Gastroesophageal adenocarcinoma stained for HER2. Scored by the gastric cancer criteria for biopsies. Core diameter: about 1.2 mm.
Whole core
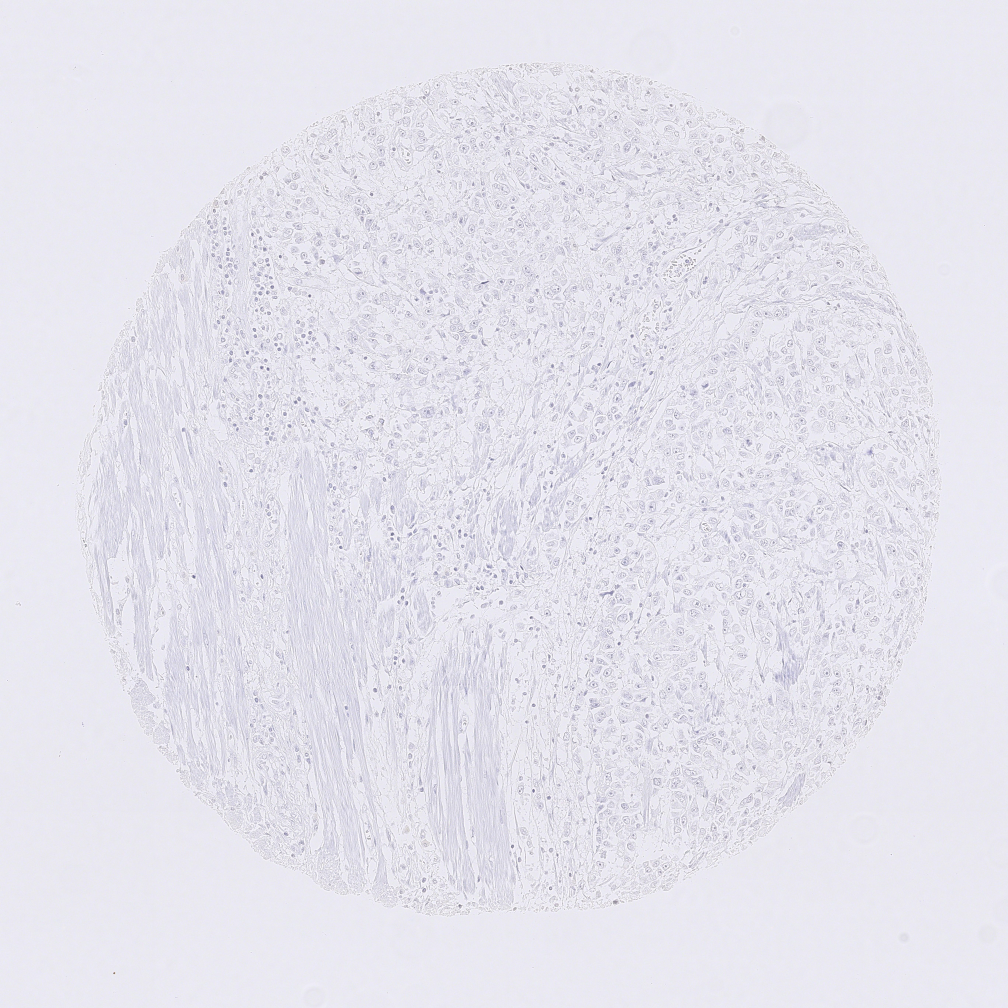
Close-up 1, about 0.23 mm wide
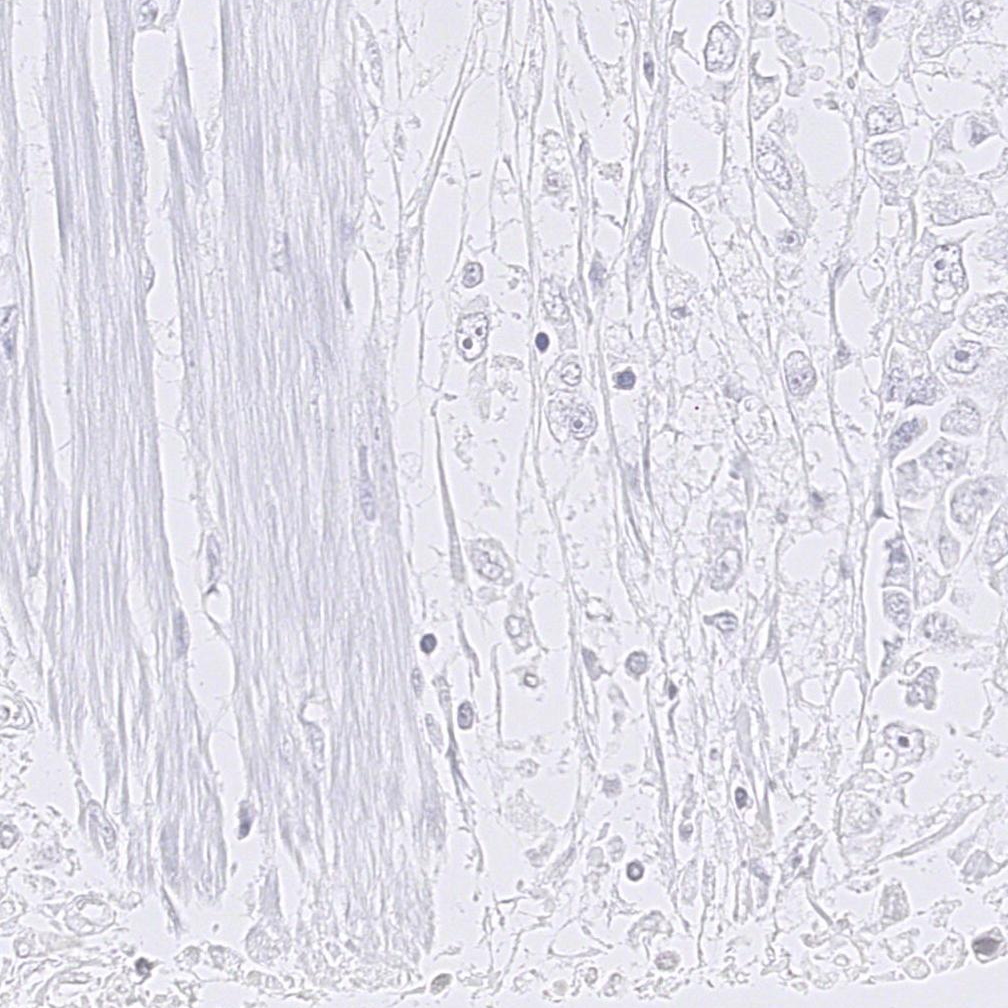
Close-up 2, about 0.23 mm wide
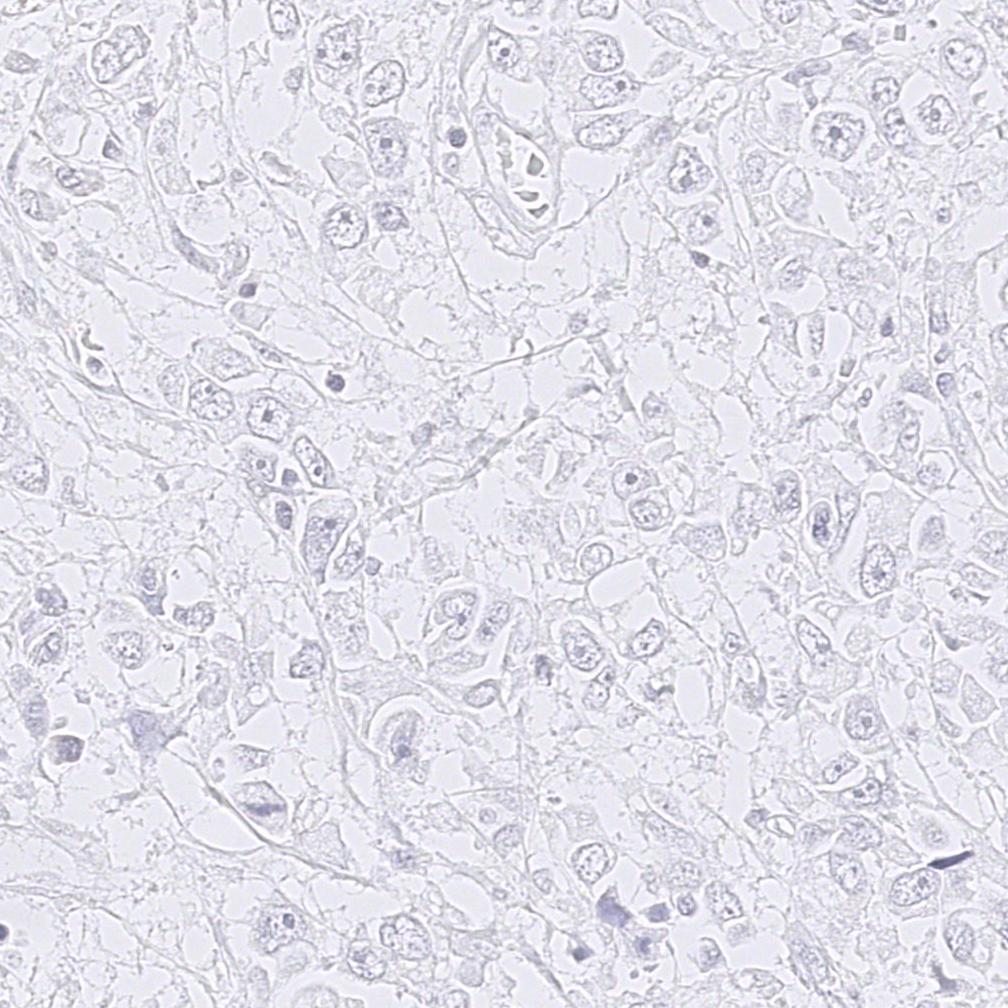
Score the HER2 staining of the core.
Score 0, which is negative.